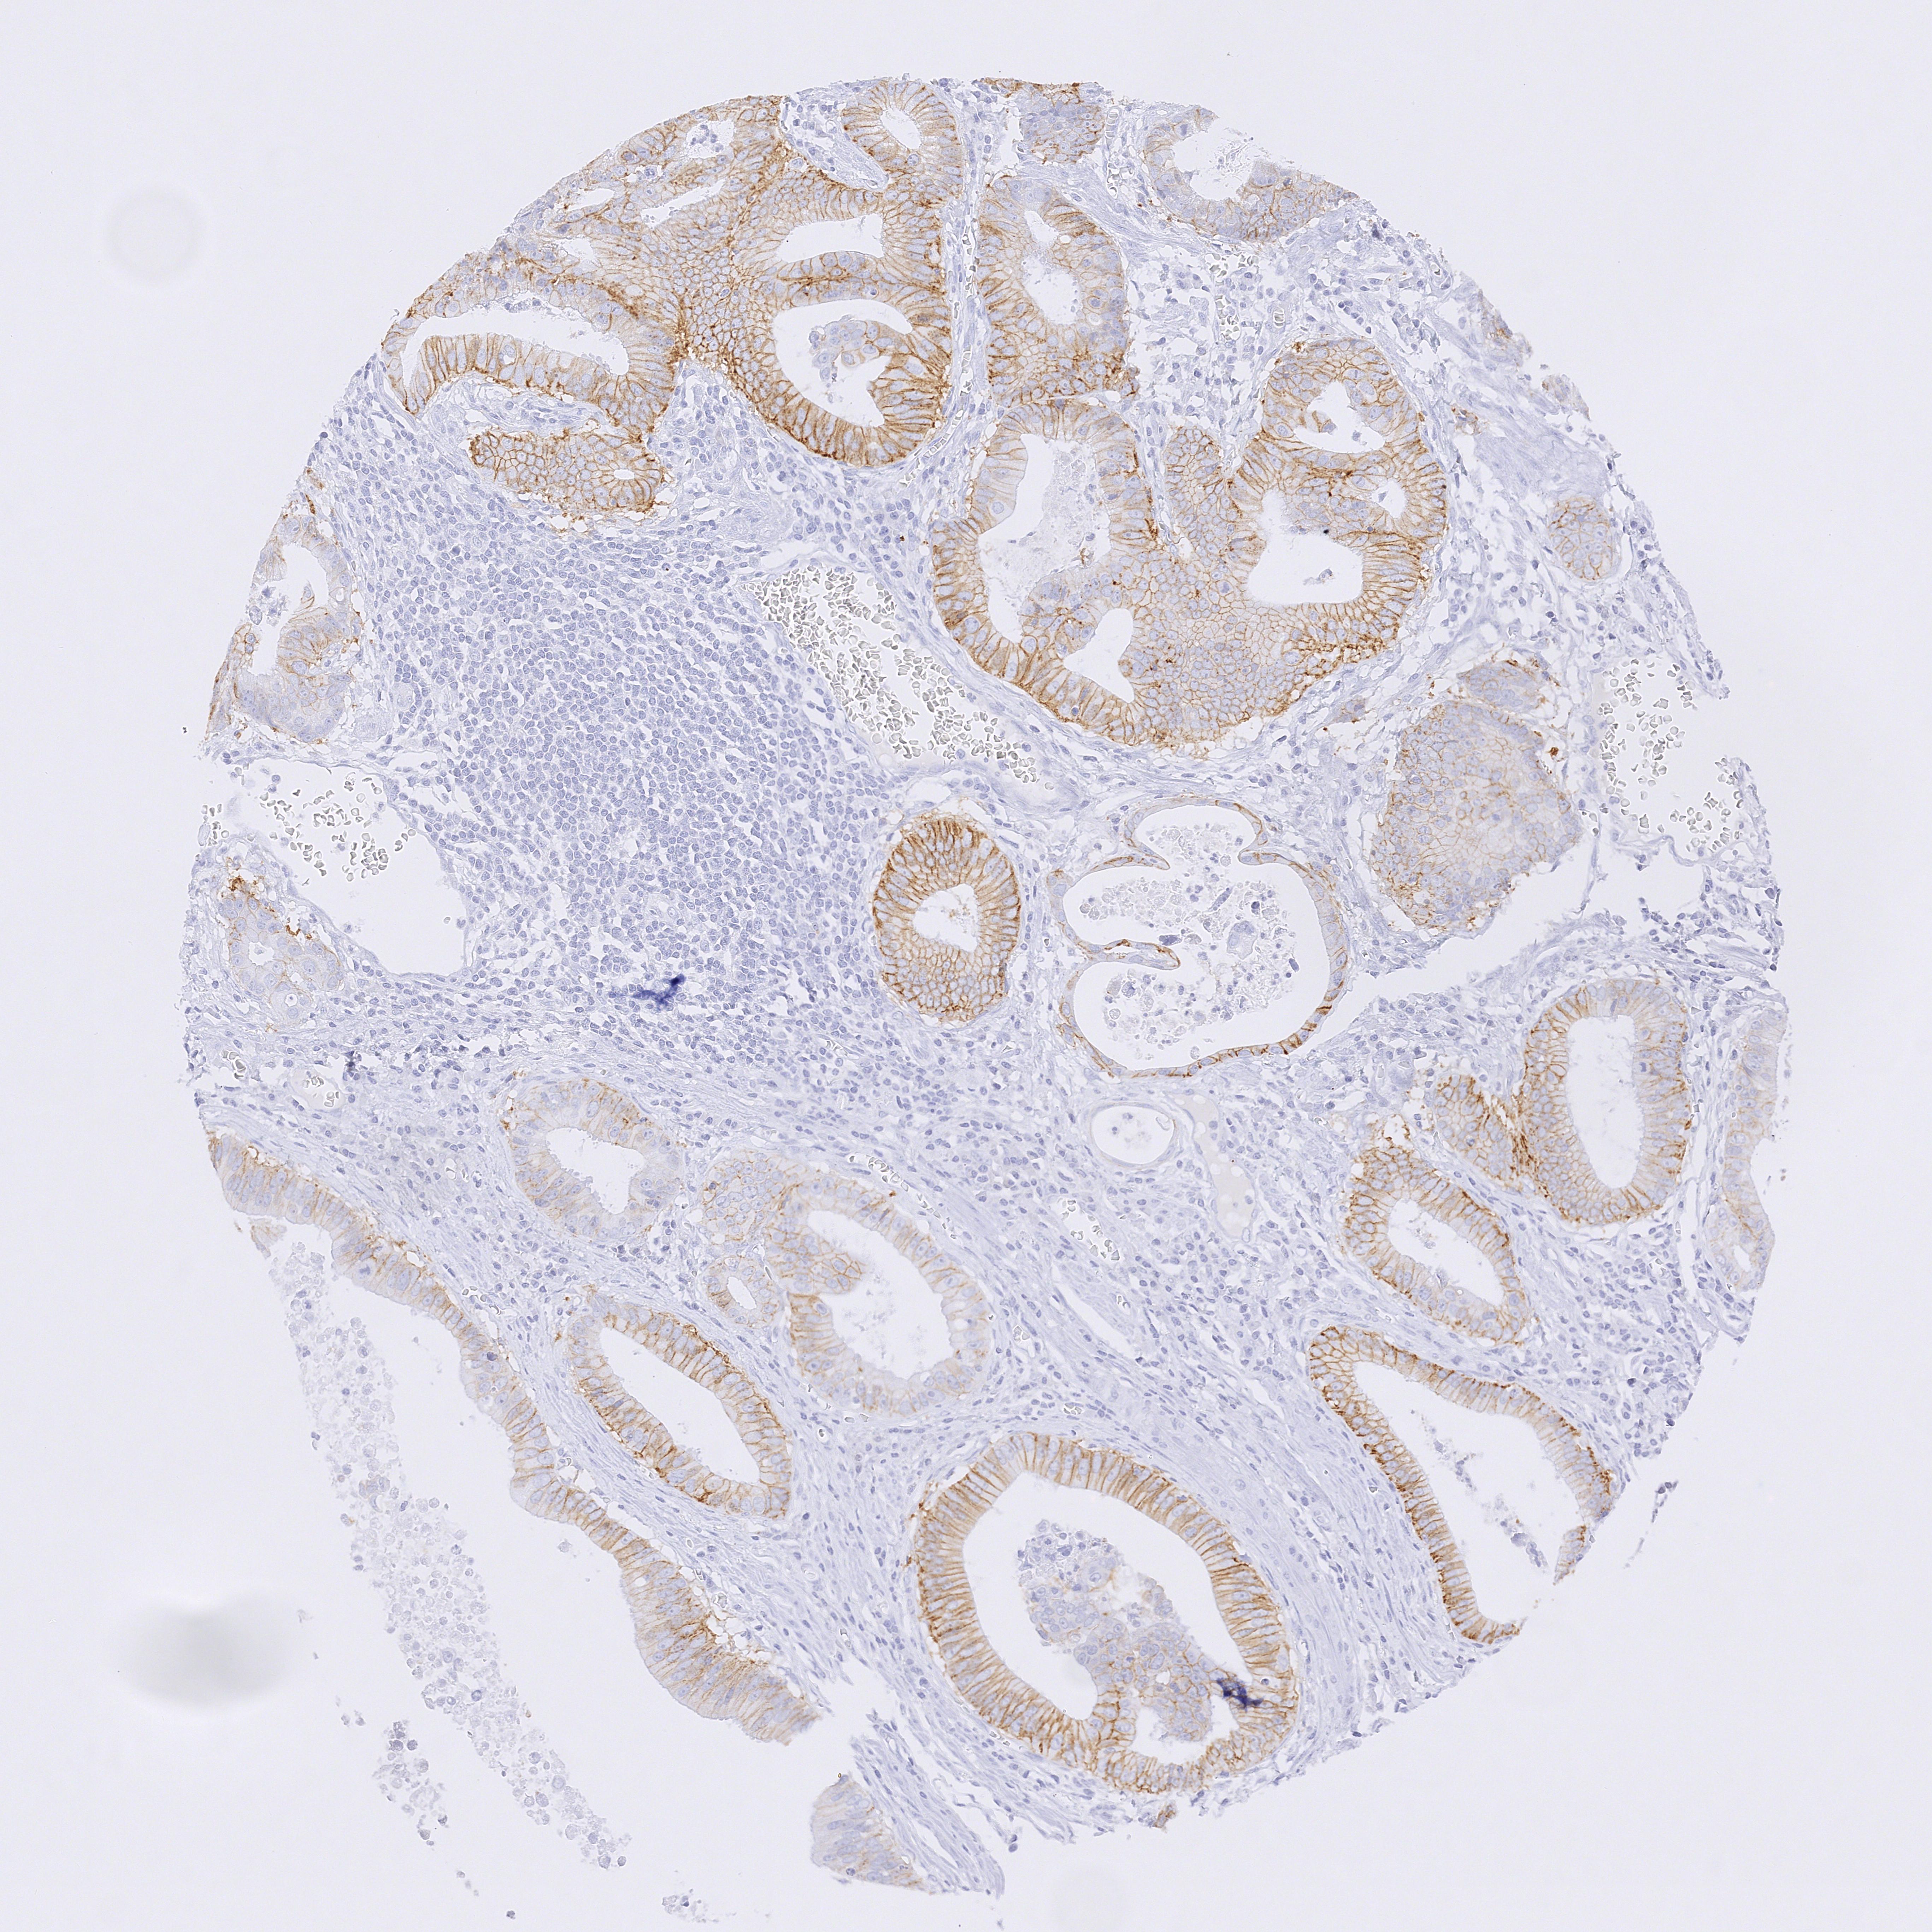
HER2 IHC on a tissue microarray spot of gastroesophageal adenocarcinoma.
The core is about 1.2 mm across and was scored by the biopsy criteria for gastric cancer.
IHC score: 2+
Interpretation: equivocal. In situ hybridization is needed.
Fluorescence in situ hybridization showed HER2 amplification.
Final HER2 status: positive.